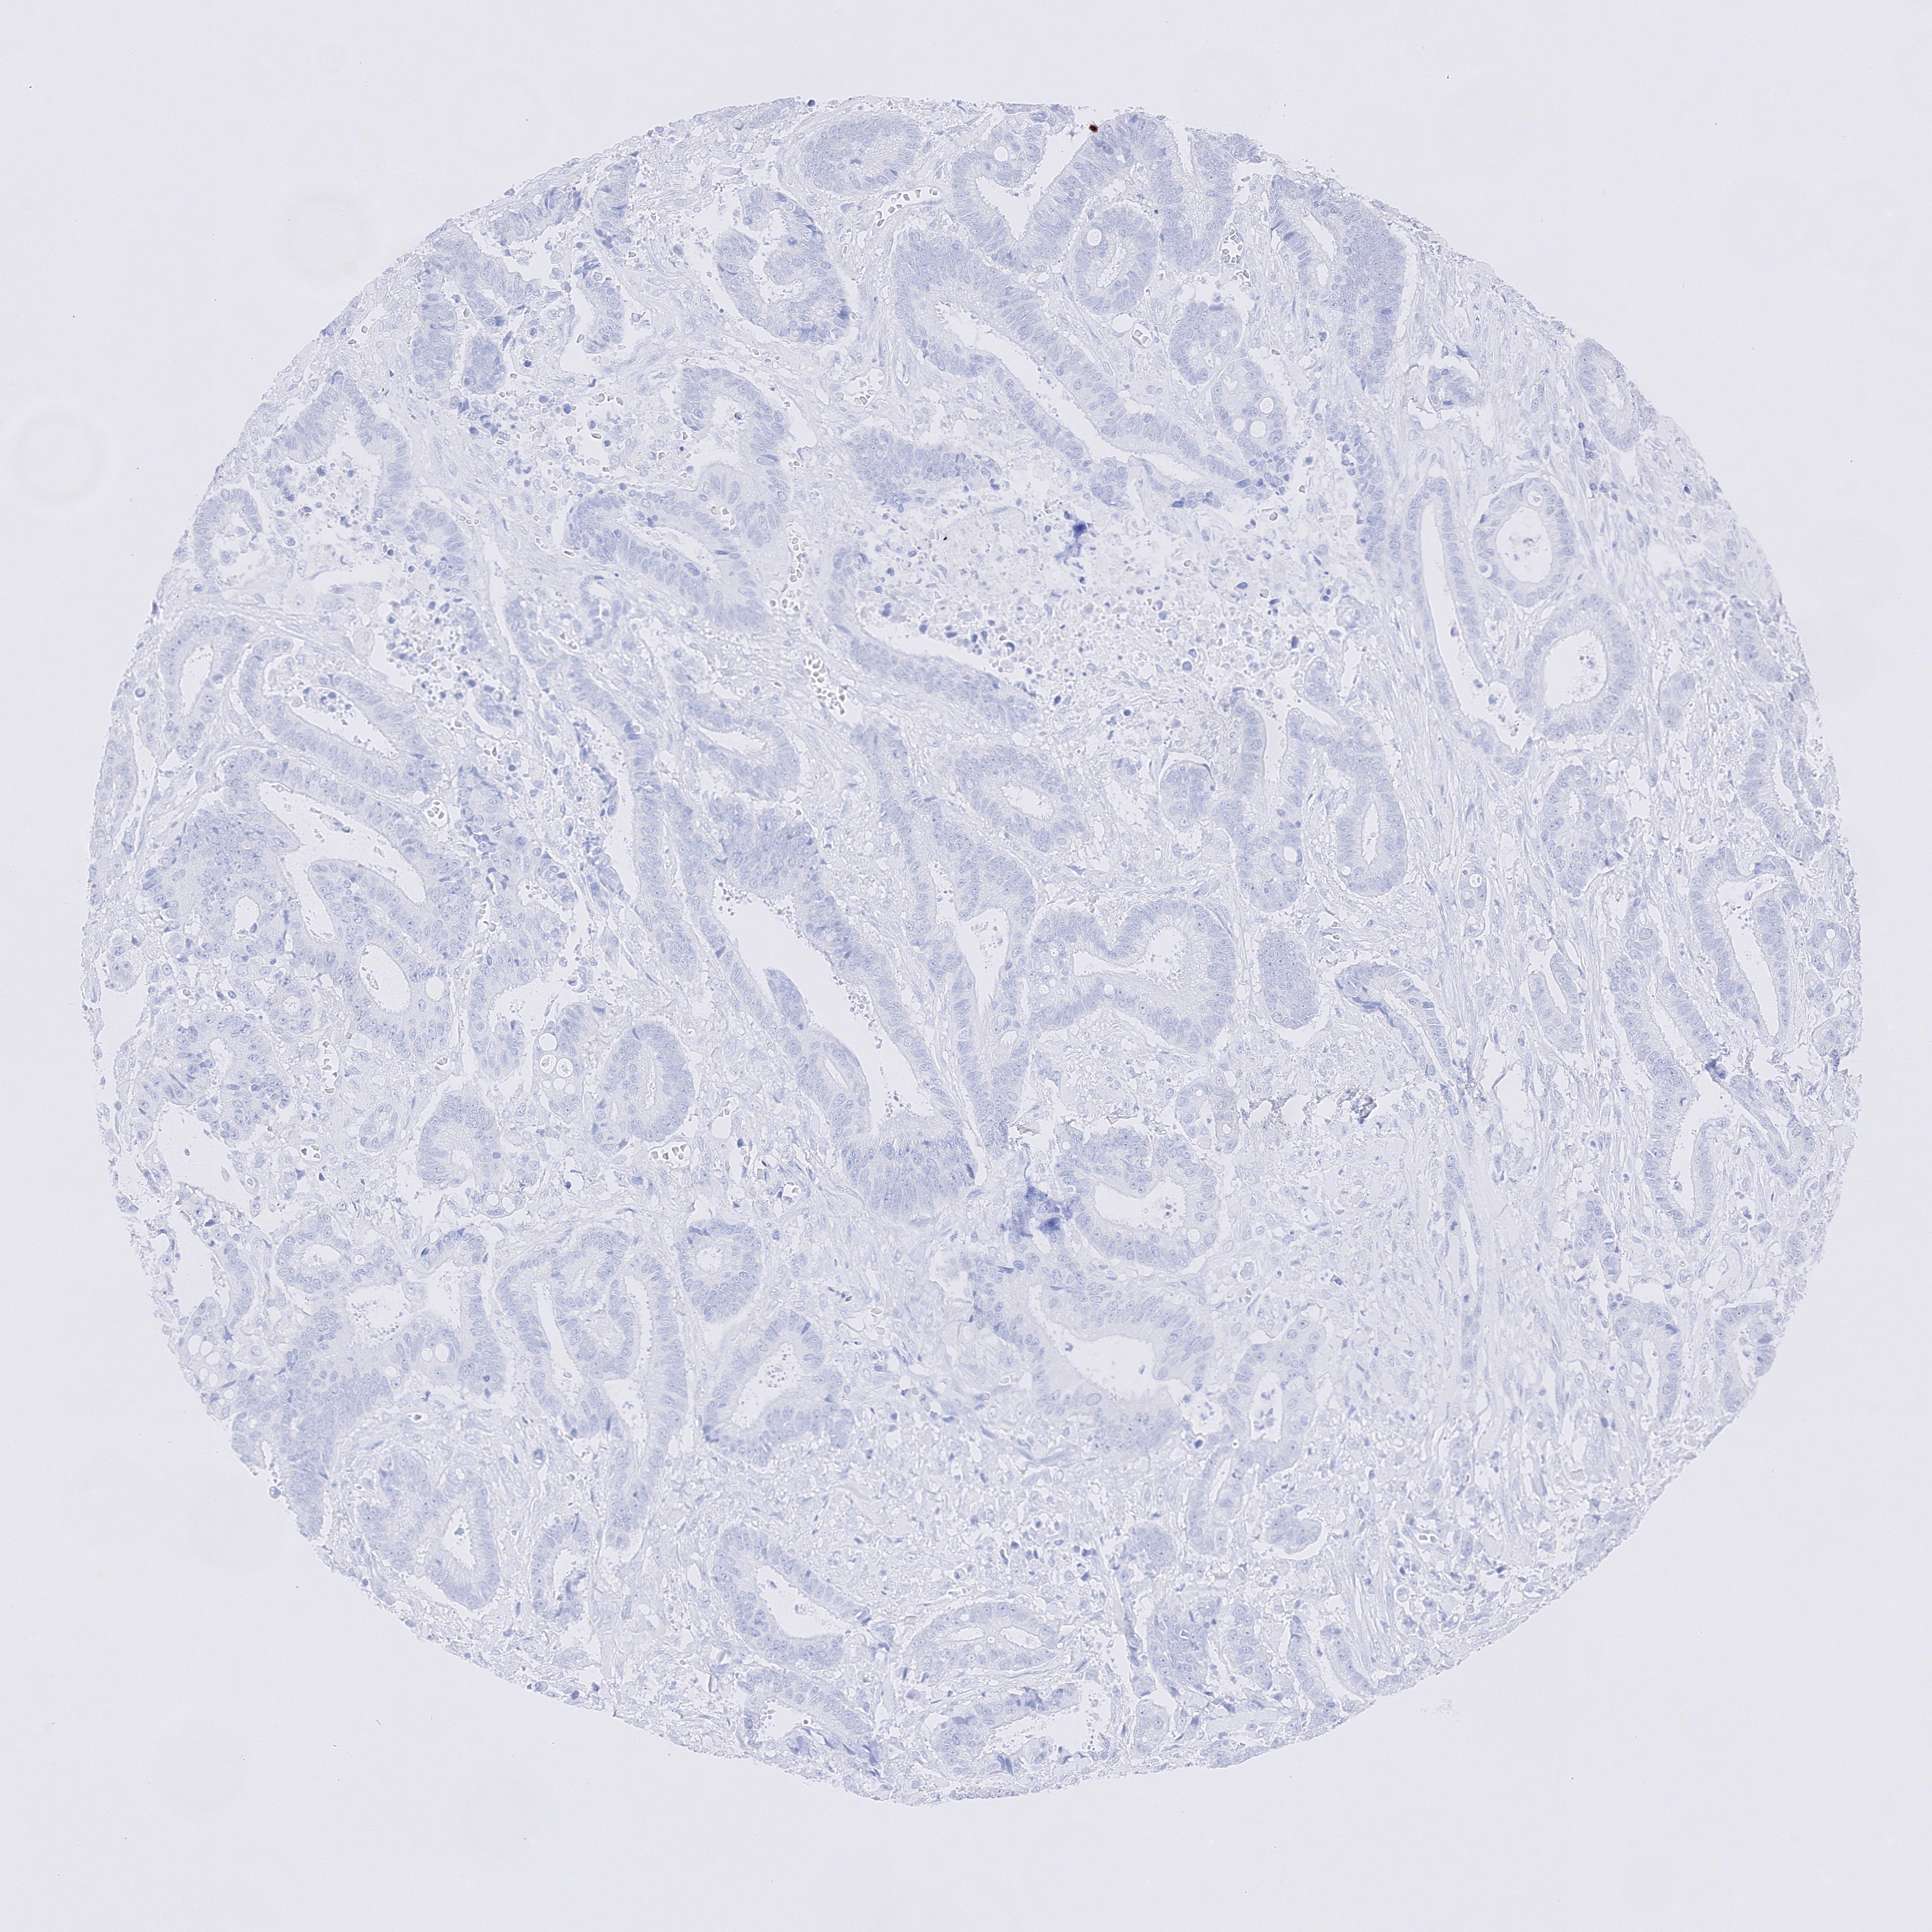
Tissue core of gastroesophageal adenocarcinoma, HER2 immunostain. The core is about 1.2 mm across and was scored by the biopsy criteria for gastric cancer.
HER2 score: 0
Interpretation: negative